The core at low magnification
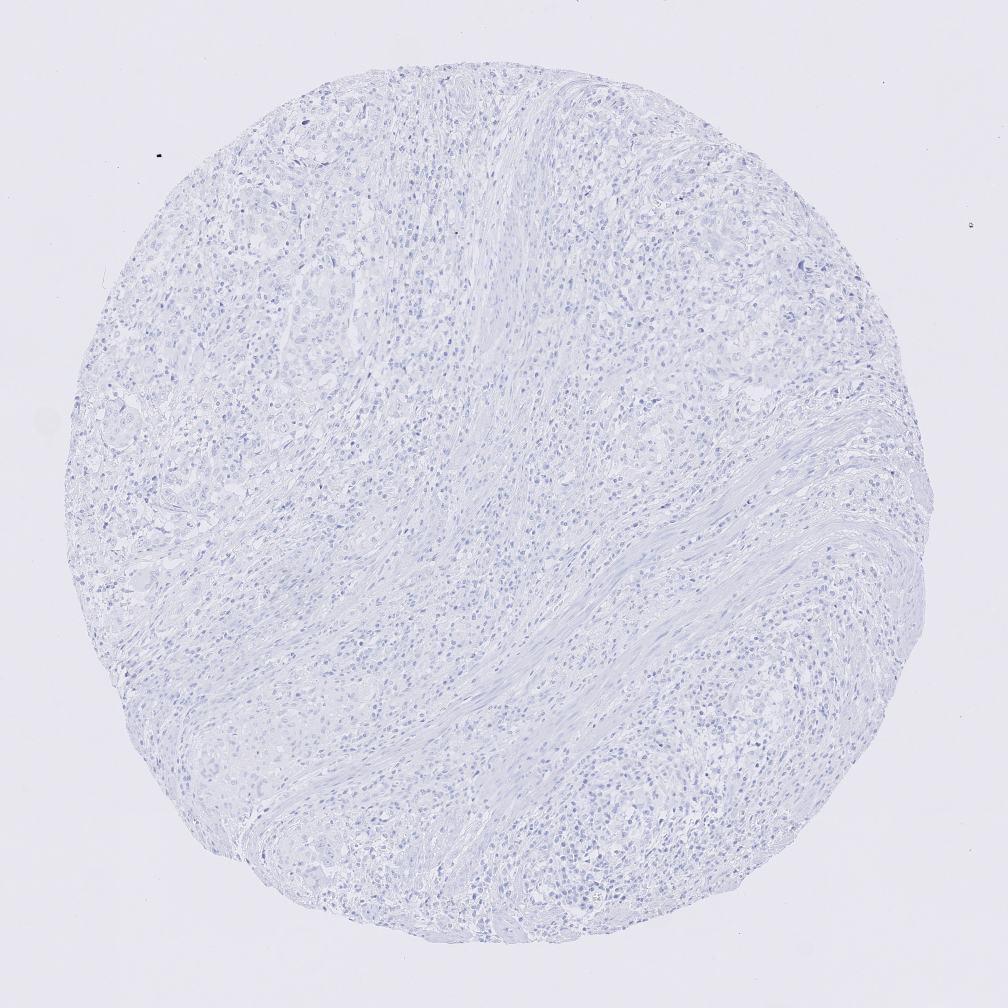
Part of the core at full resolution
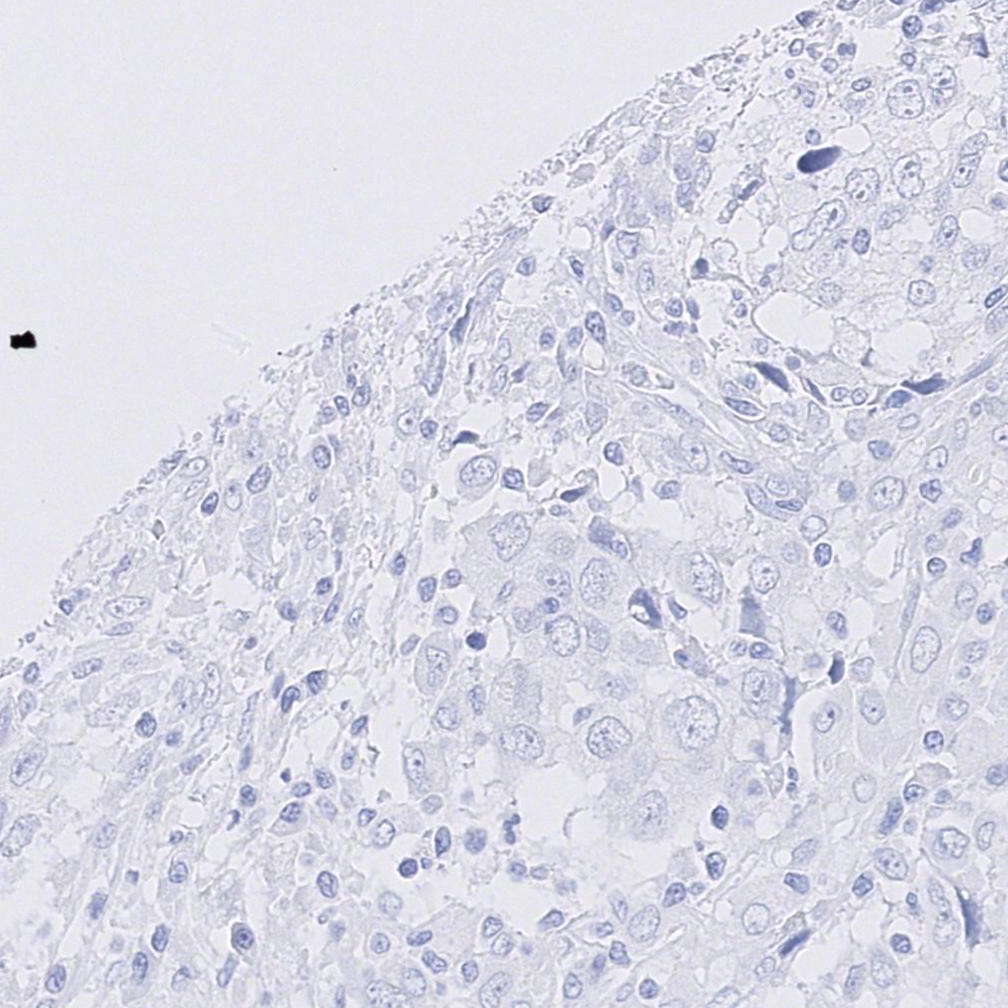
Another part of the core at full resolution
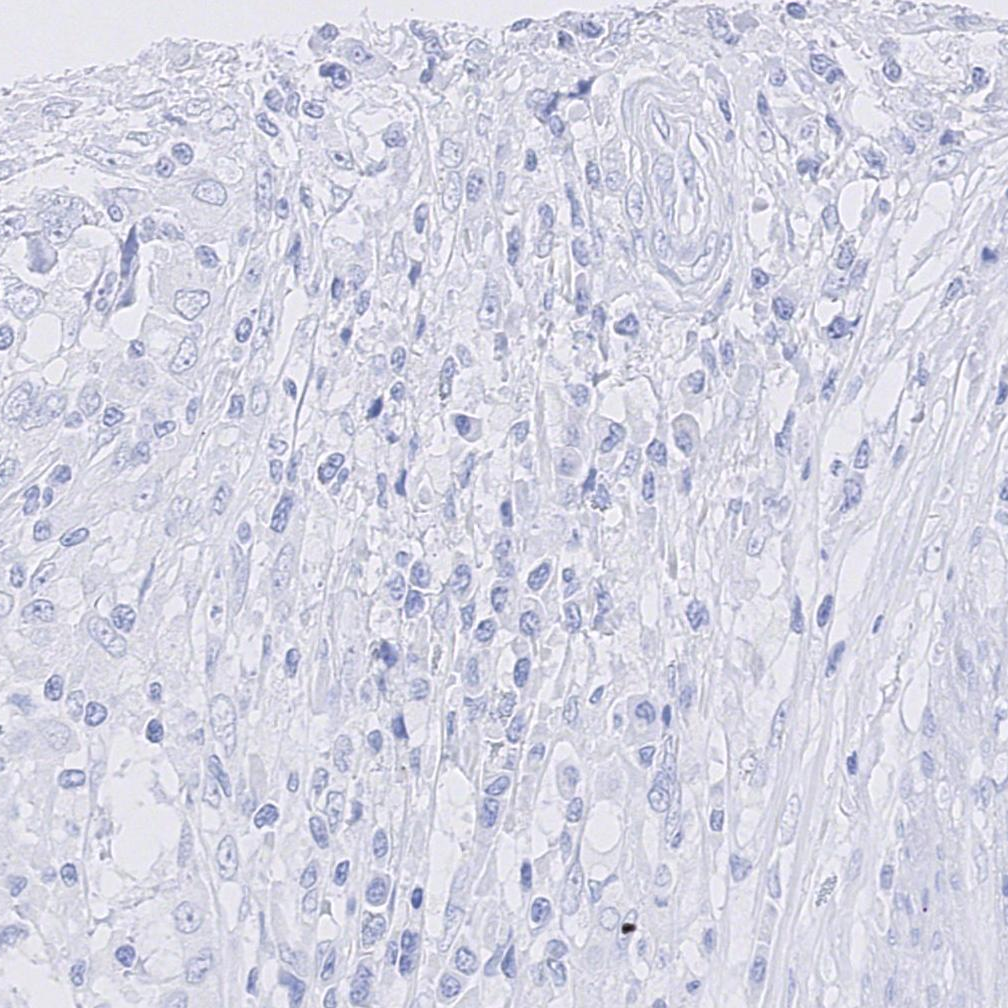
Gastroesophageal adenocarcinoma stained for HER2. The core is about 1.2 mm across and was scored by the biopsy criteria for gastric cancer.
HER2 score: 0
Interpretation: negative